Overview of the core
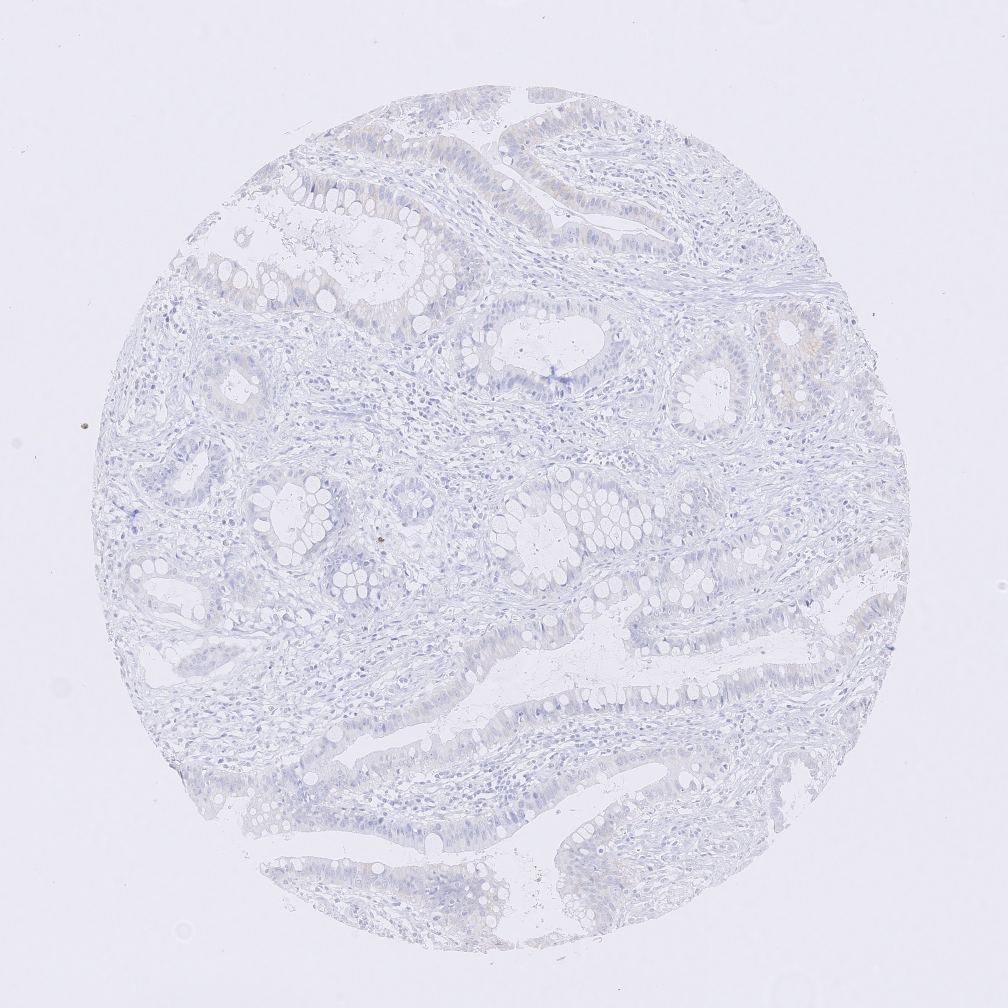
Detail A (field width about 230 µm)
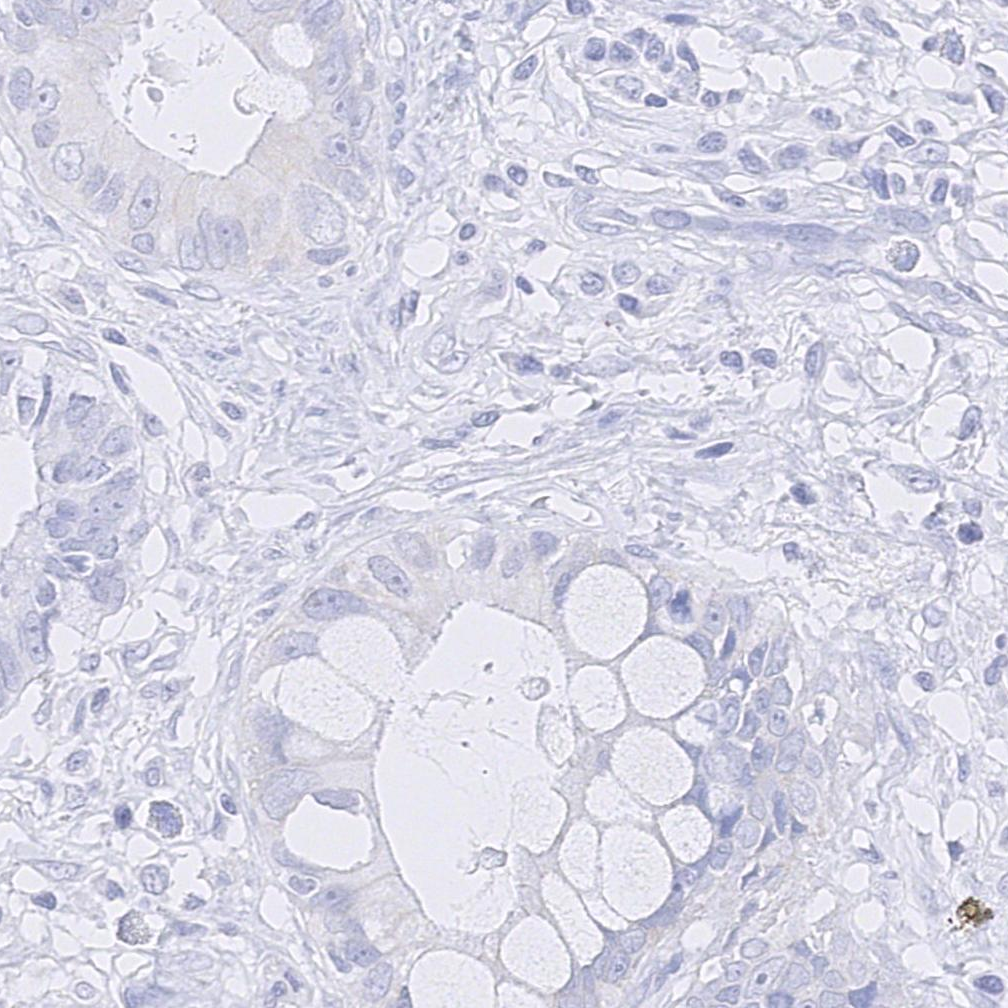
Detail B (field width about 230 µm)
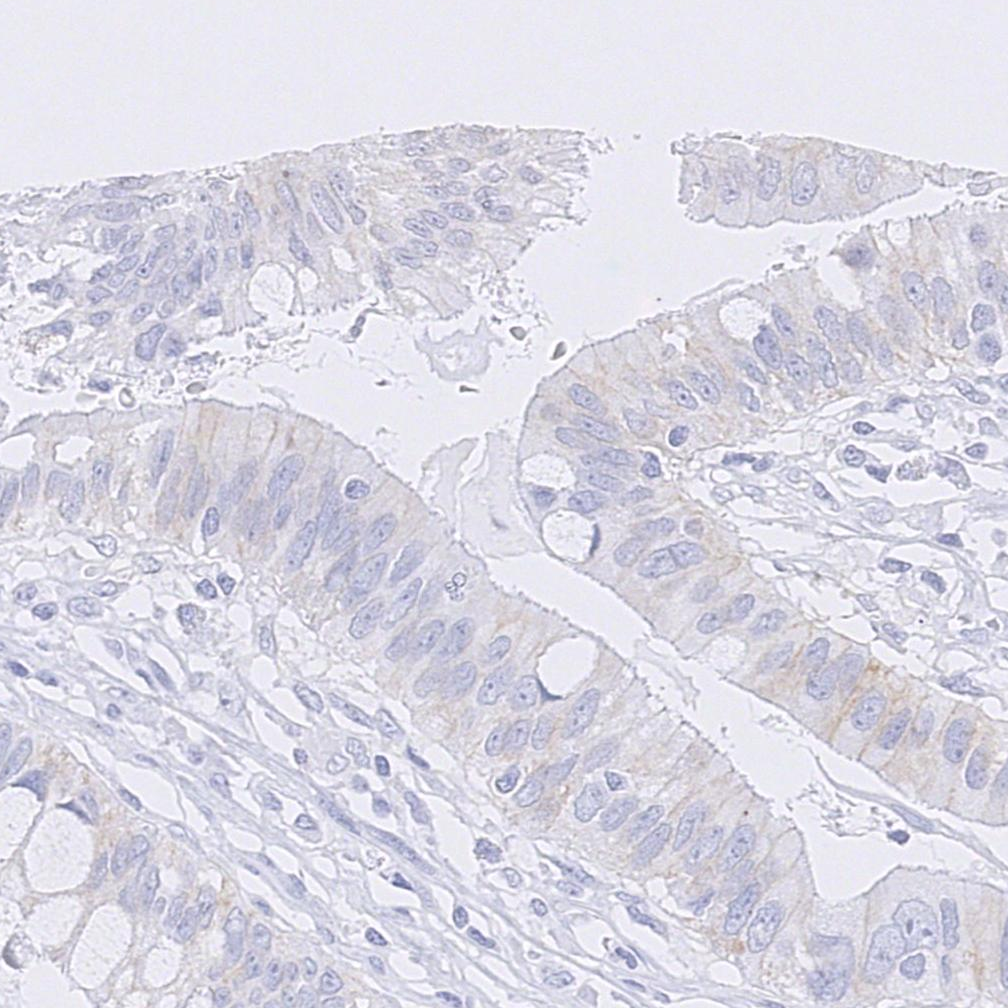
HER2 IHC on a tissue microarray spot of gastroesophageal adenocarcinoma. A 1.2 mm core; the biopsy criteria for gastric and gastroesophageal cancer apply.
{"her2_ihc_score": "0", "interpretation": "negative"}